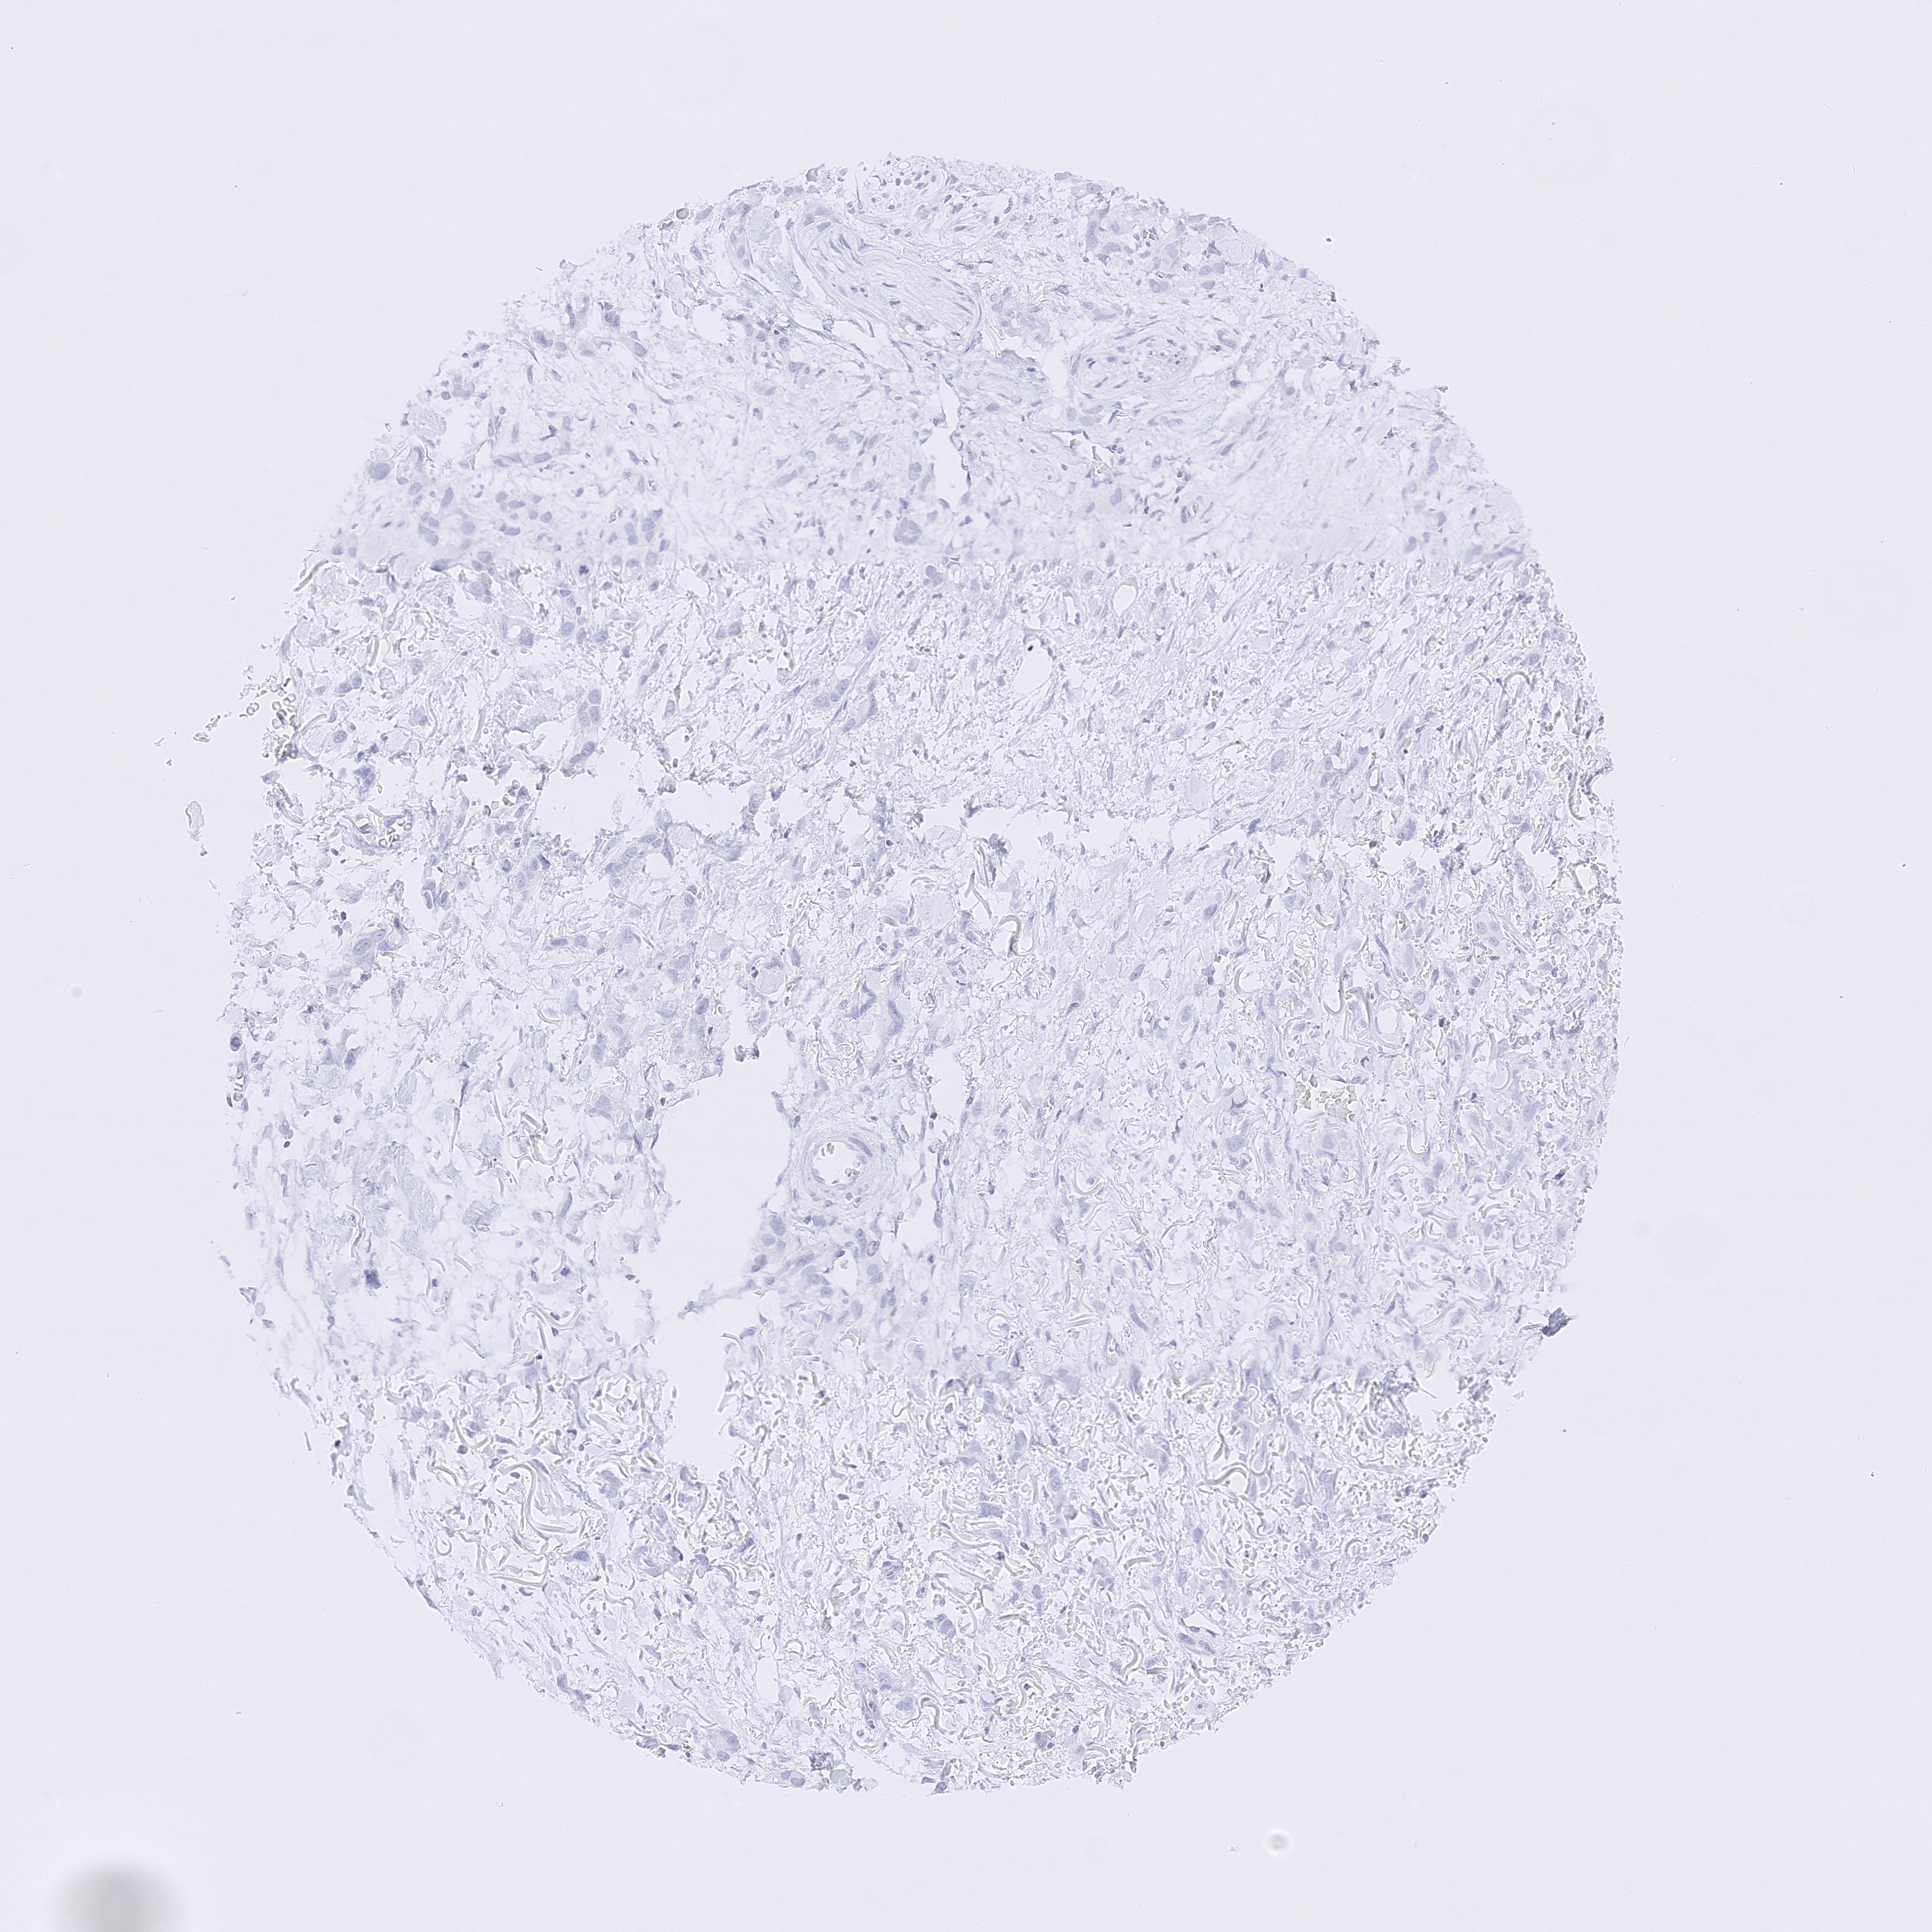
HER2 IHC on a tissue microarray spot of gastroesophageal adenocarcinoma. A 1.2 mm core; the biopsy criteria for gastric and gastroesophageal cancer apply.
HER2 IHC score: 0
Interpretation: negative